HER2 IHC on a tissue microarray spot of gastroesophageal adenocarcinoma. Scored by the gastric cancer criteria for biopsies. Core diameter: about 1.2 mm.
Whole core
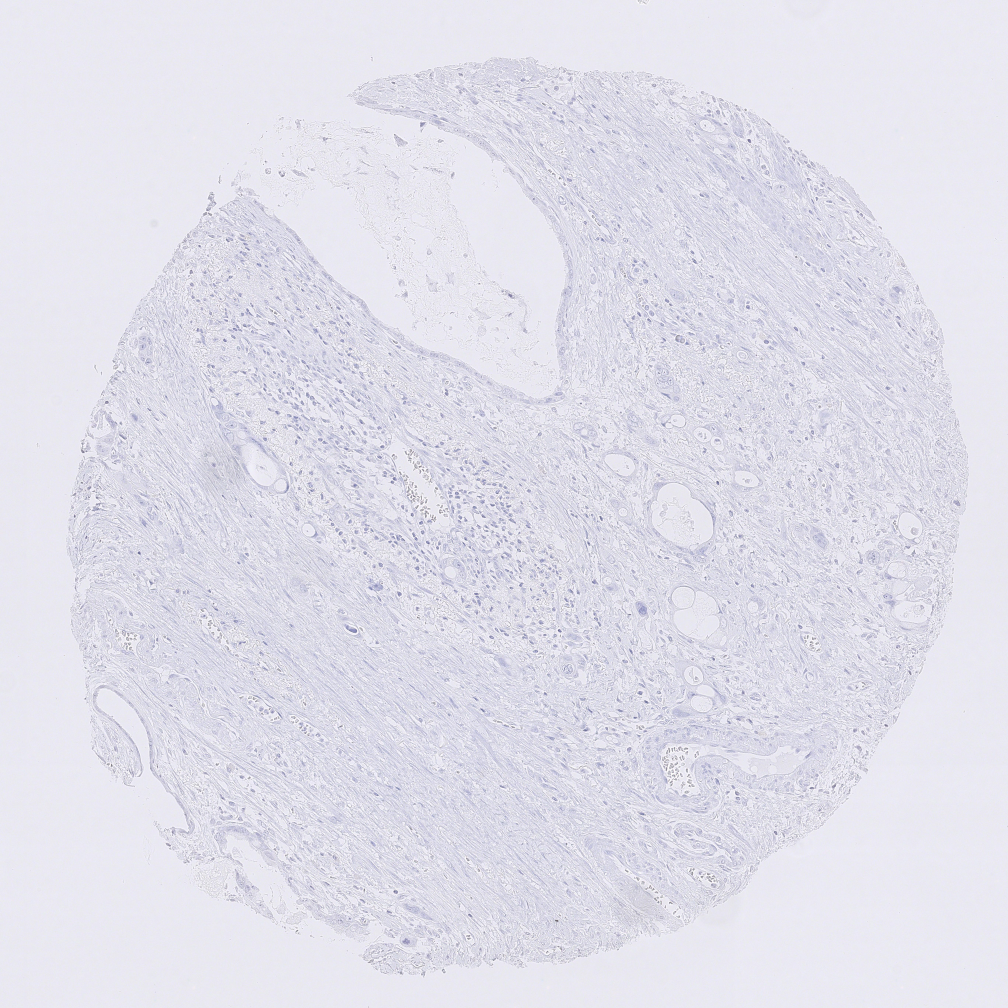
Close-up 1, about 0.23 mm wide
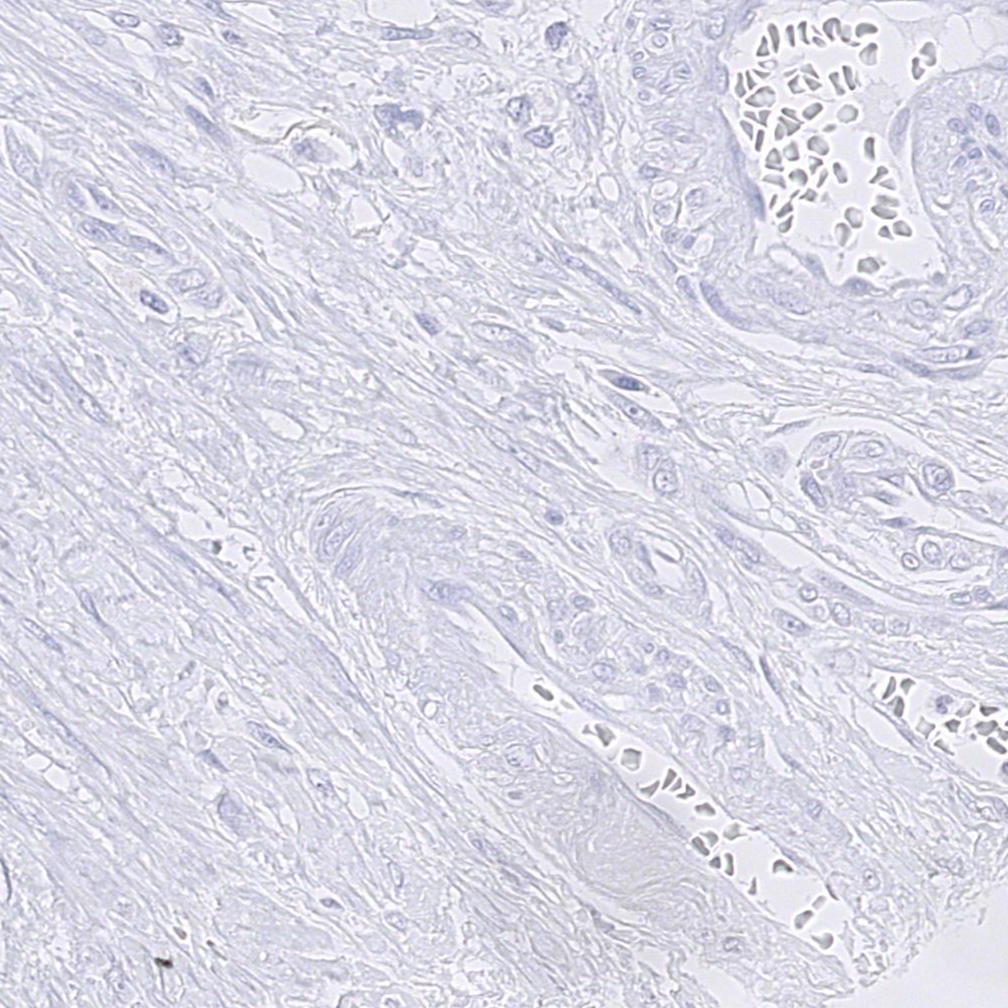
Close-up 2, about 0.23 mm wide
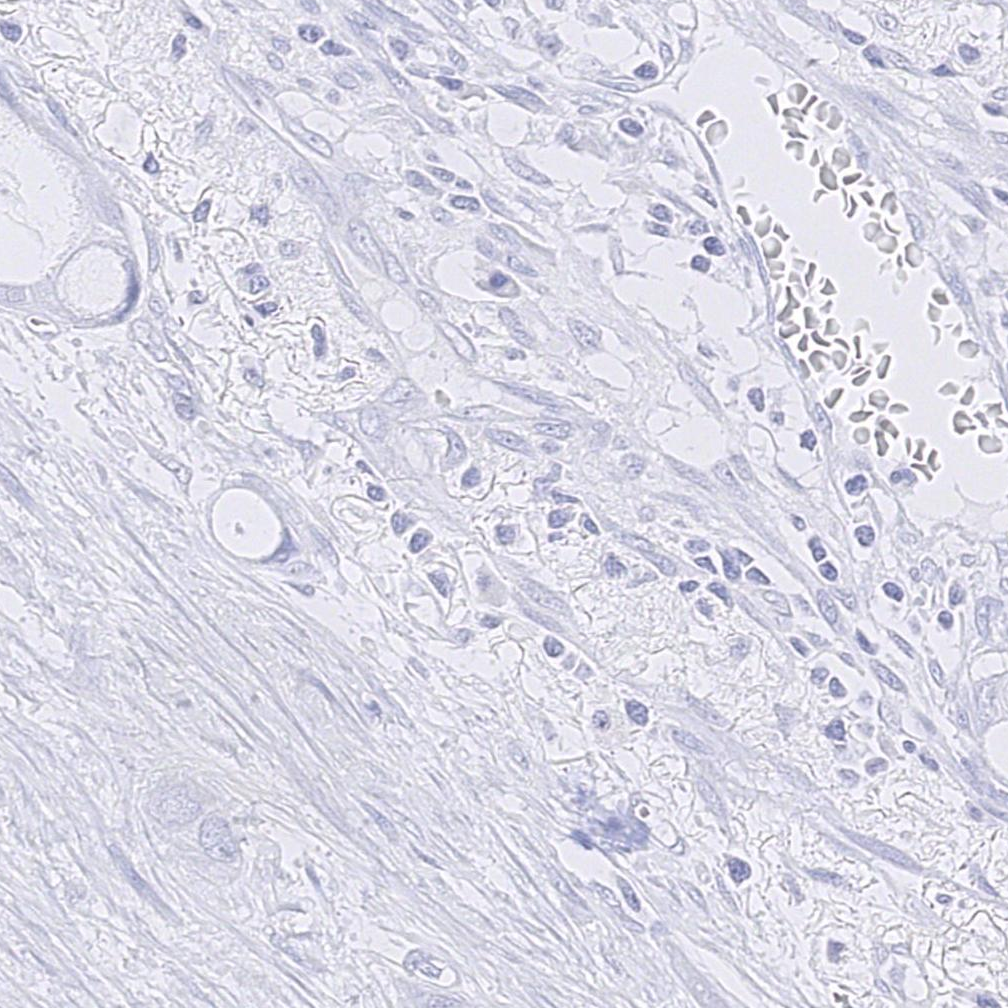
IHC score: 0
Interpretation: negative